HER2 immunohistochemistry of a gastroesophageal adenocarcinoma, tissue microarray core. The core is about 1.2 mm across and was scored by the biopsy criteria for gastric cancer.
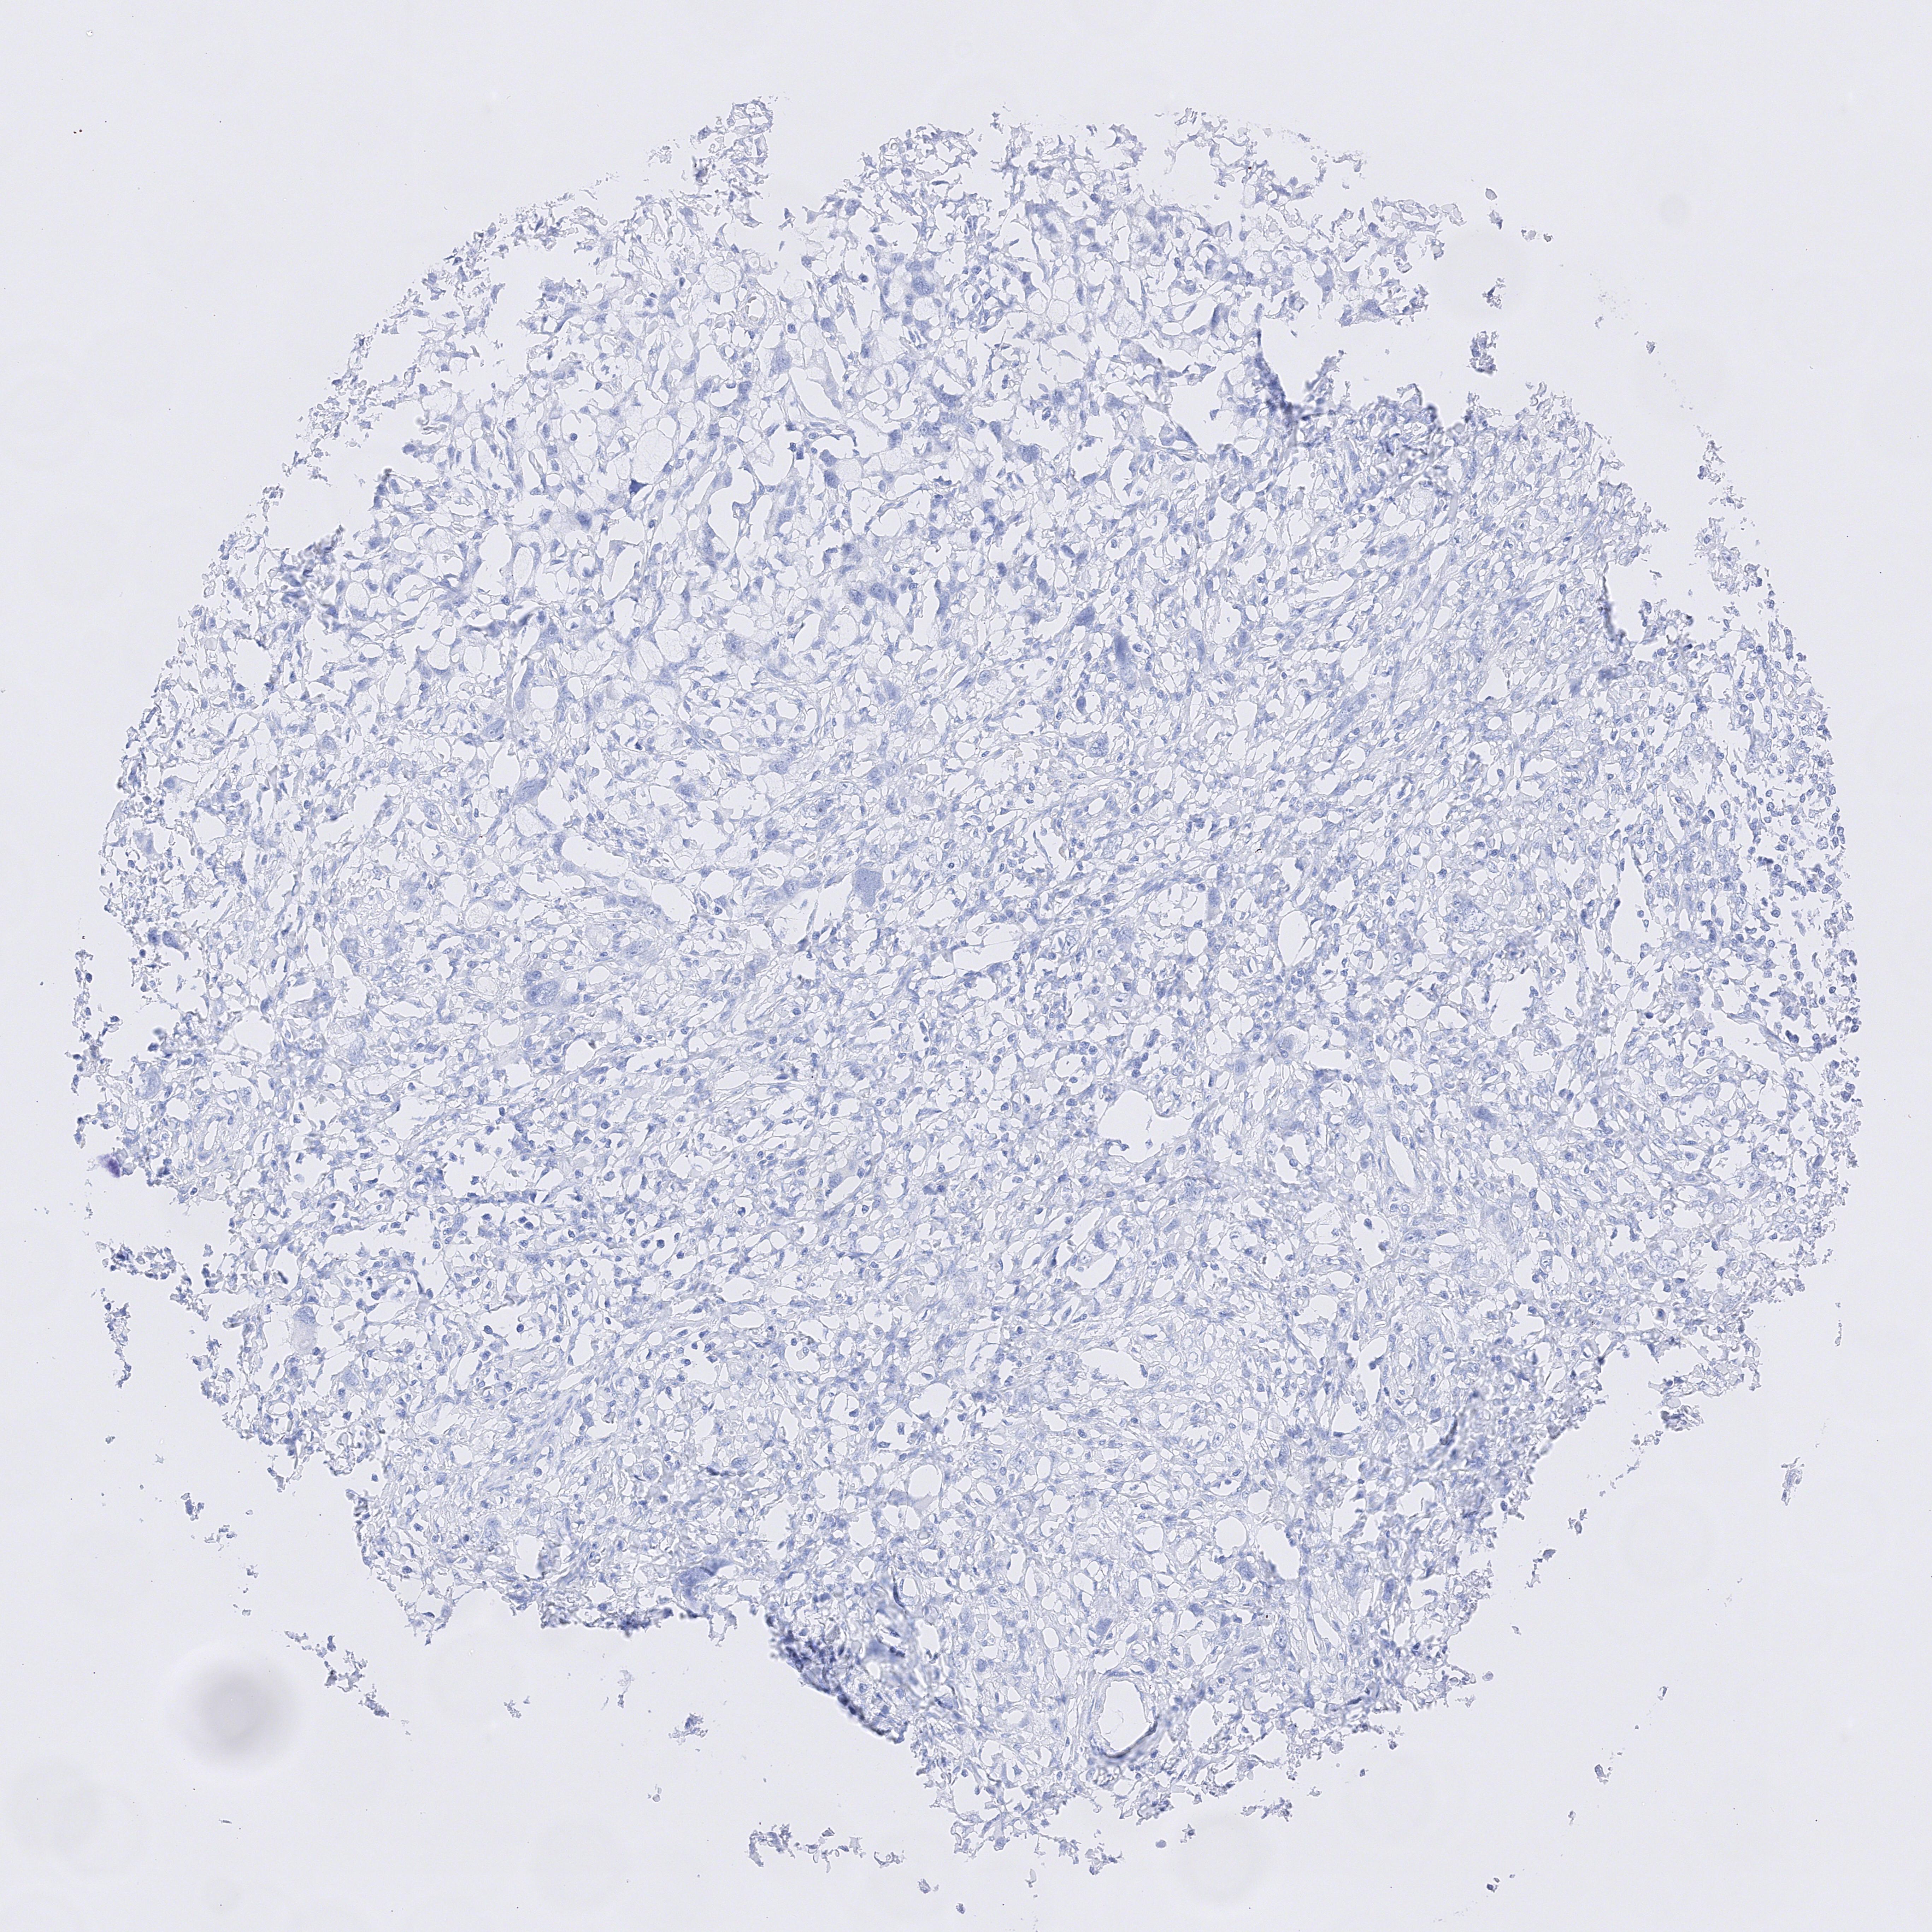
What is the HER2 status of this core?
The core is HER2-negative.